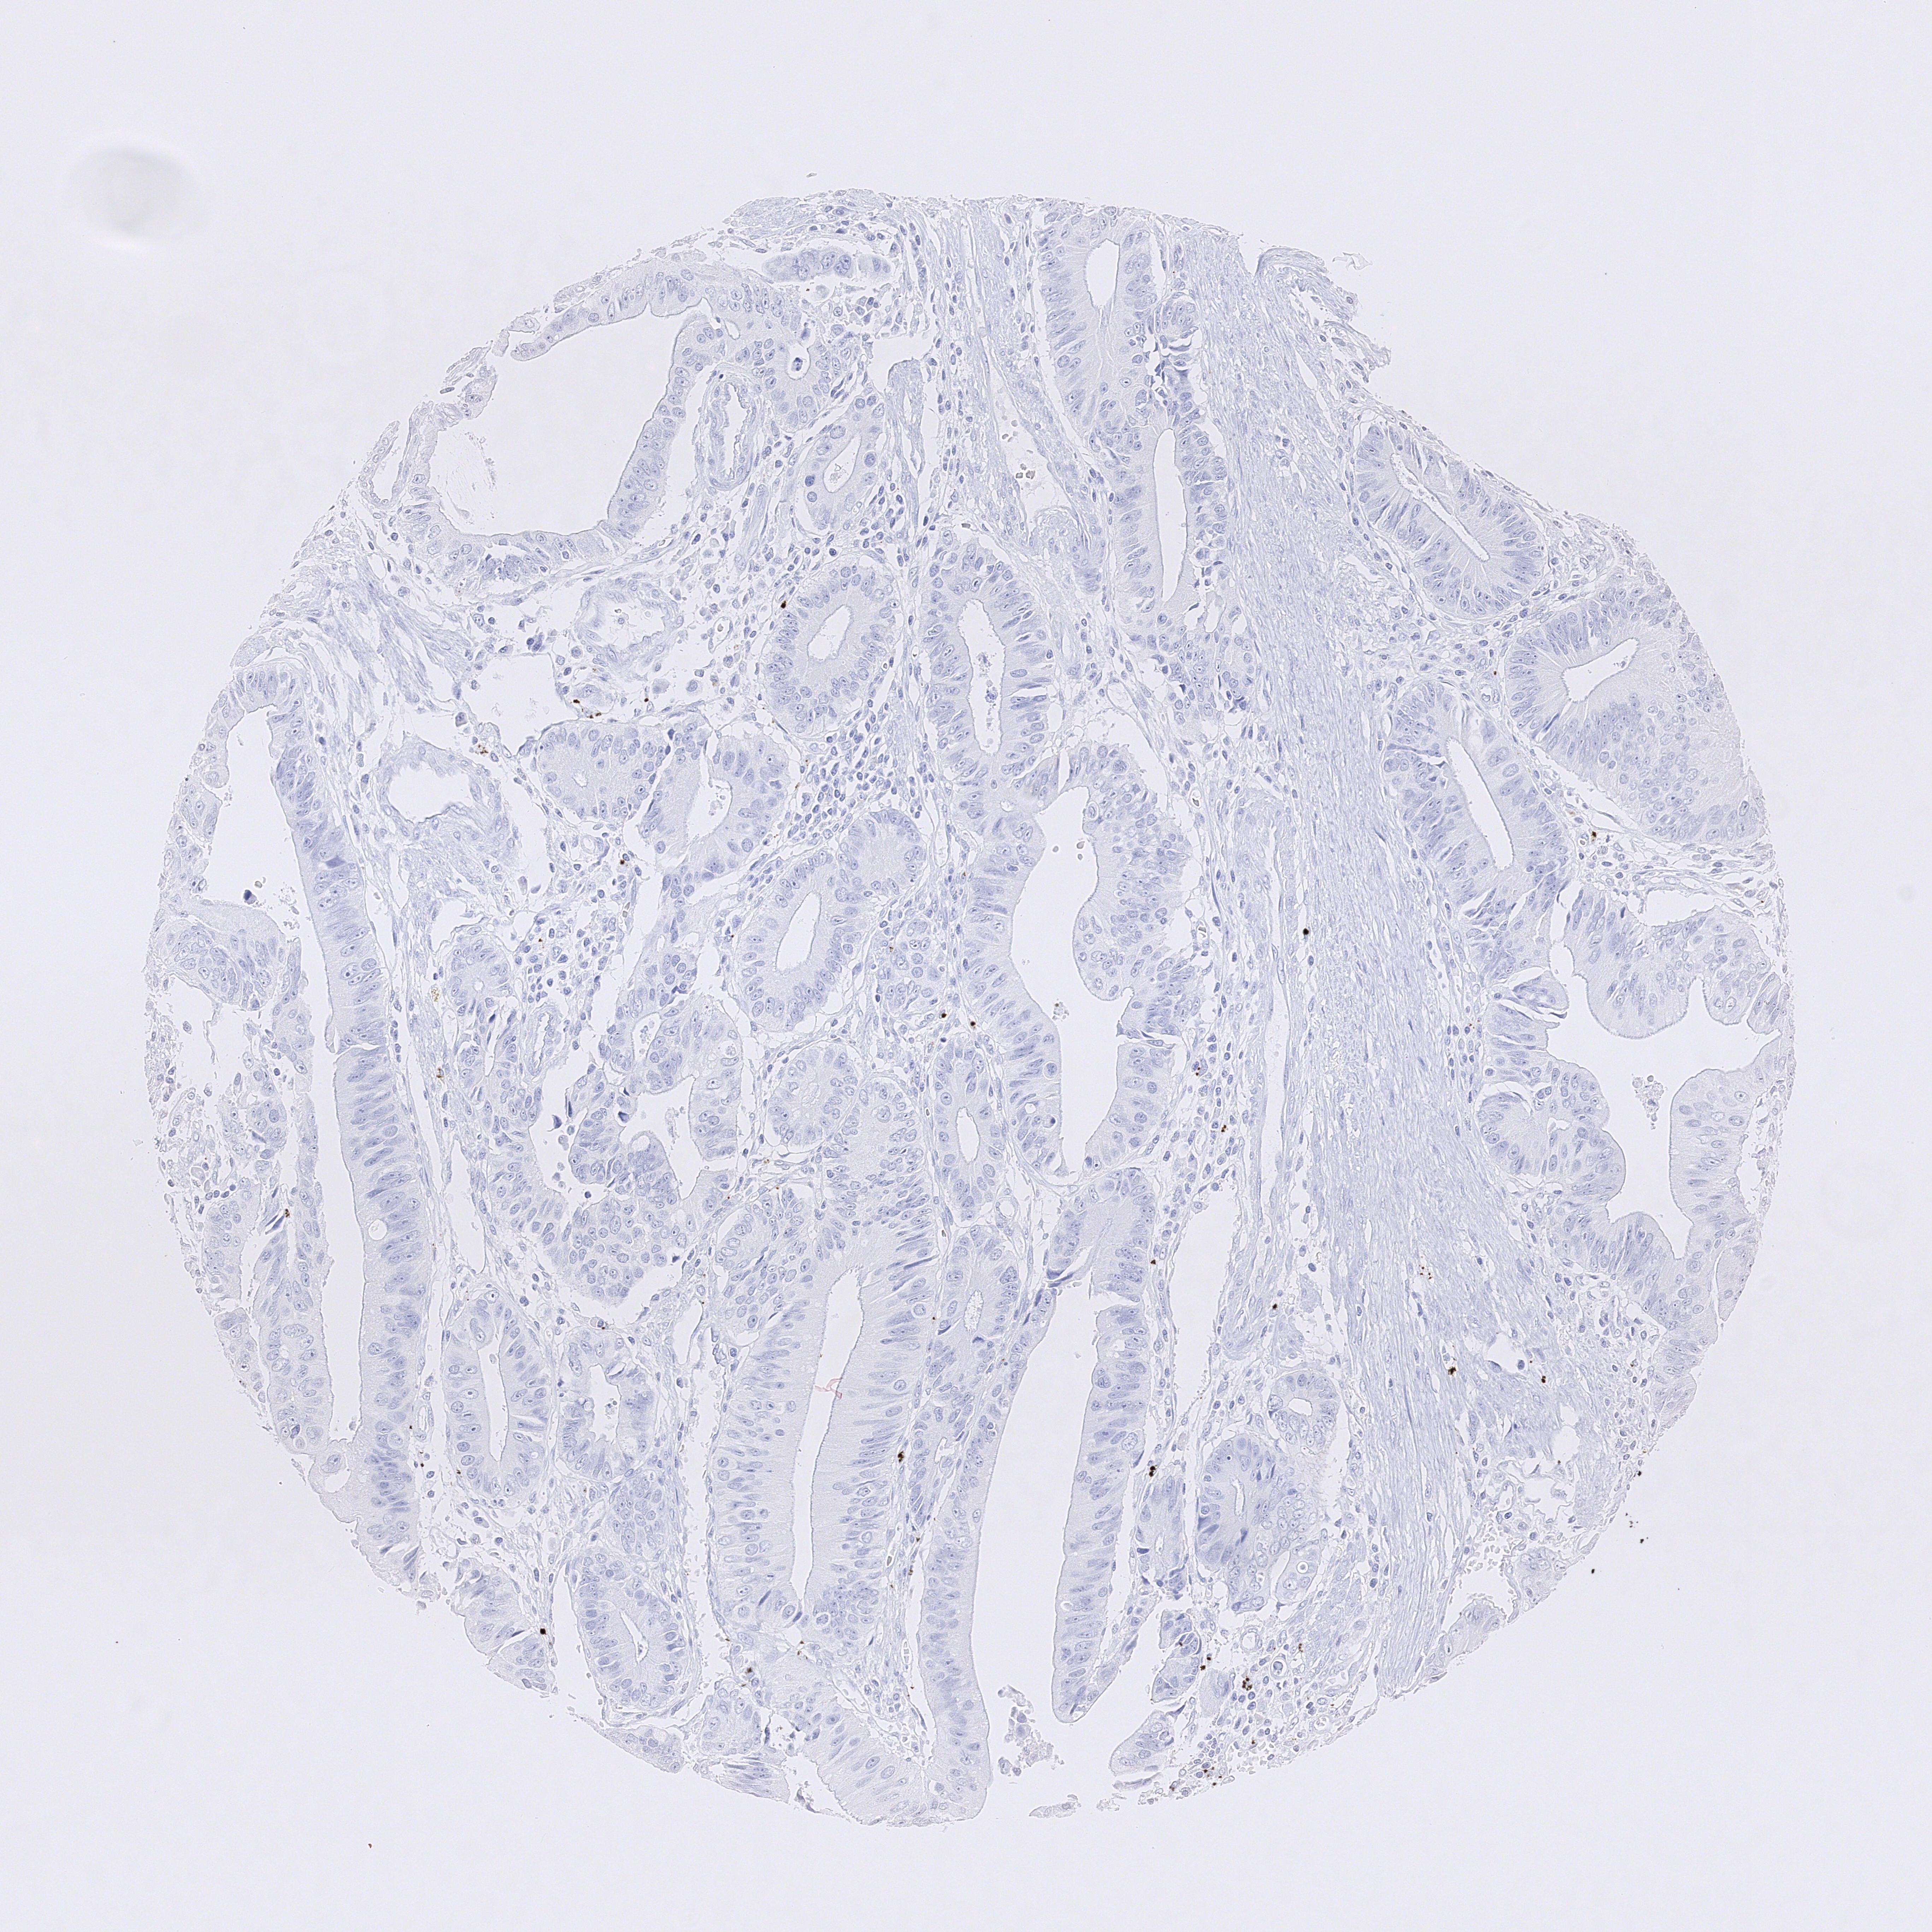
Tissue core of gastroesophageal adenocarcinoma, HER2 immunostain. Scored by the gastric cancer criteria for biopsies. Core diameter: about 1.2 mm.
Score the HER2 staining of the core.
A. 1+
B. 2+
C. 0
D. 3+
C. 0